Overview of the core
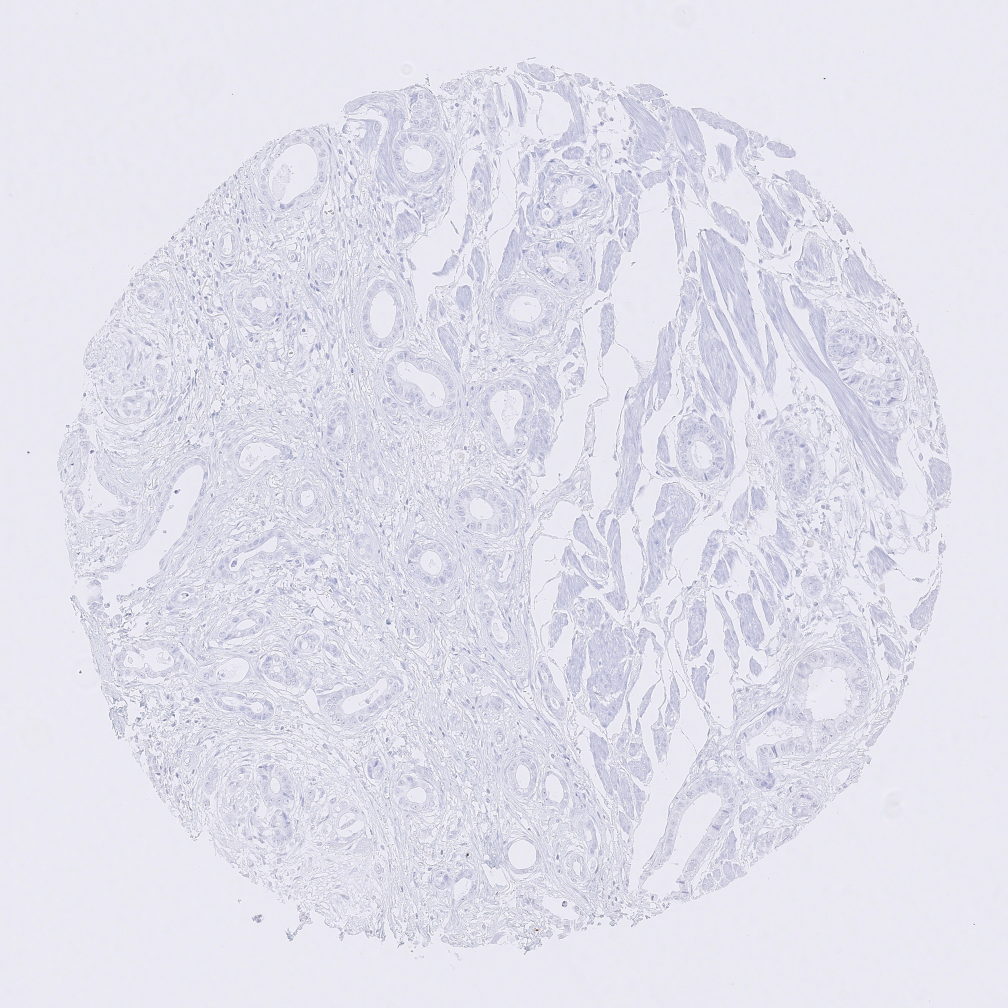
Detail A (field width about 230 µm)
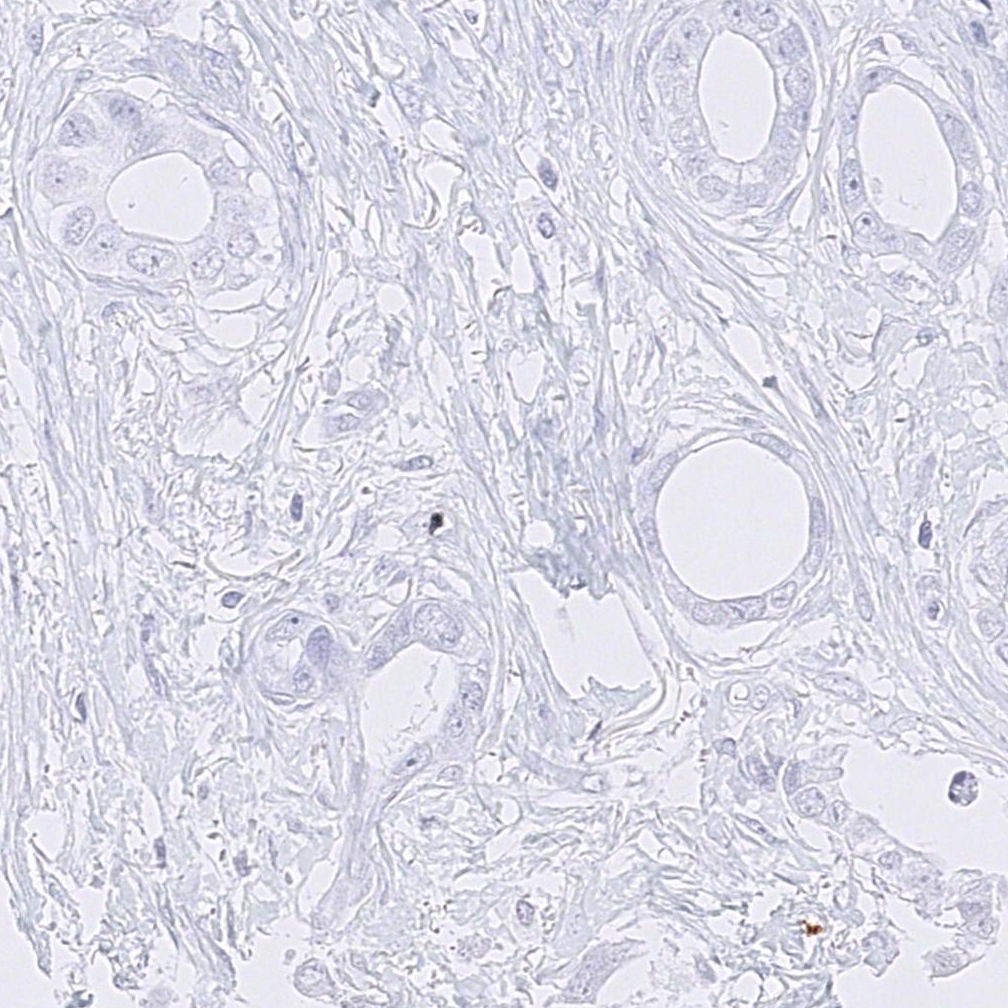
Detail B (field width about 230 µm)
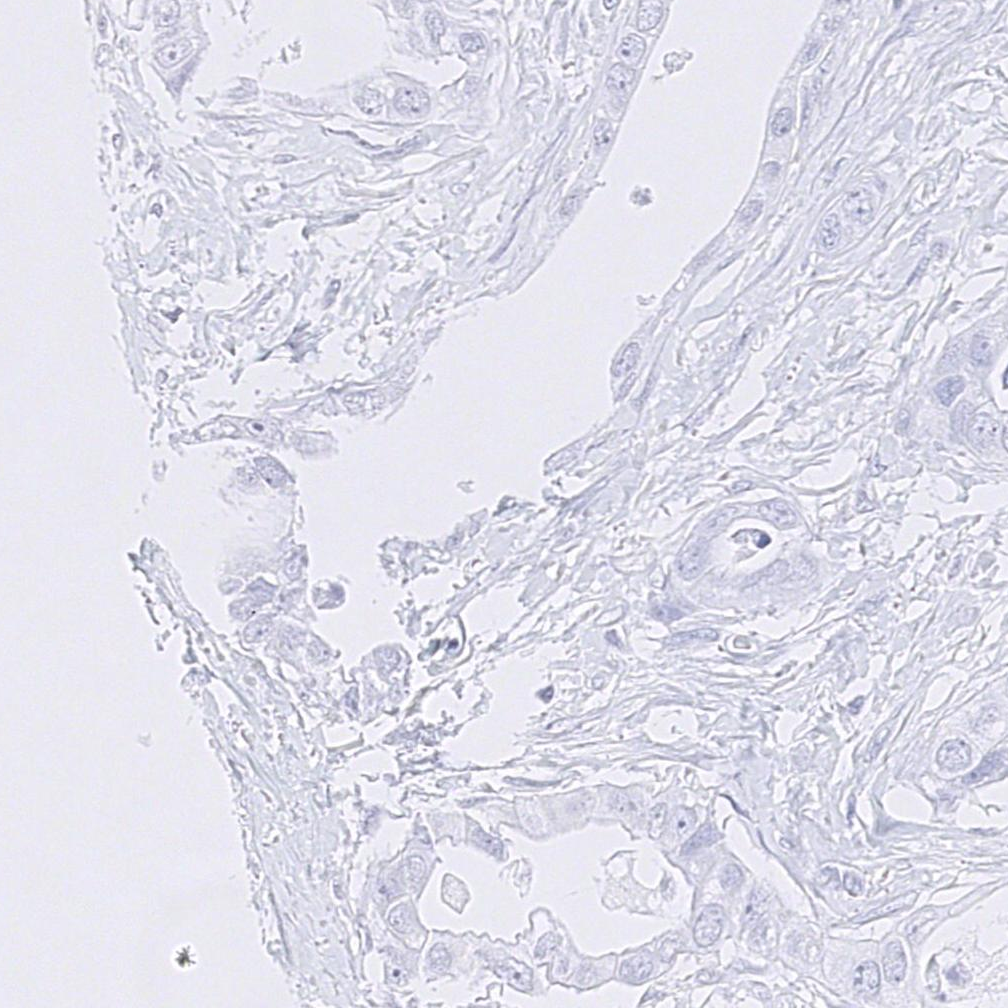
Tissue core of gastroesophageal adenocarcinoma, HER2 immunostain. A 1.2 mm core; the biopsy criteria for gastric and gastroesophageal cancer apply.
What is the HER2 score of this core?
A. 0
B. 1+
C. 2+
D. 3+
A. 0